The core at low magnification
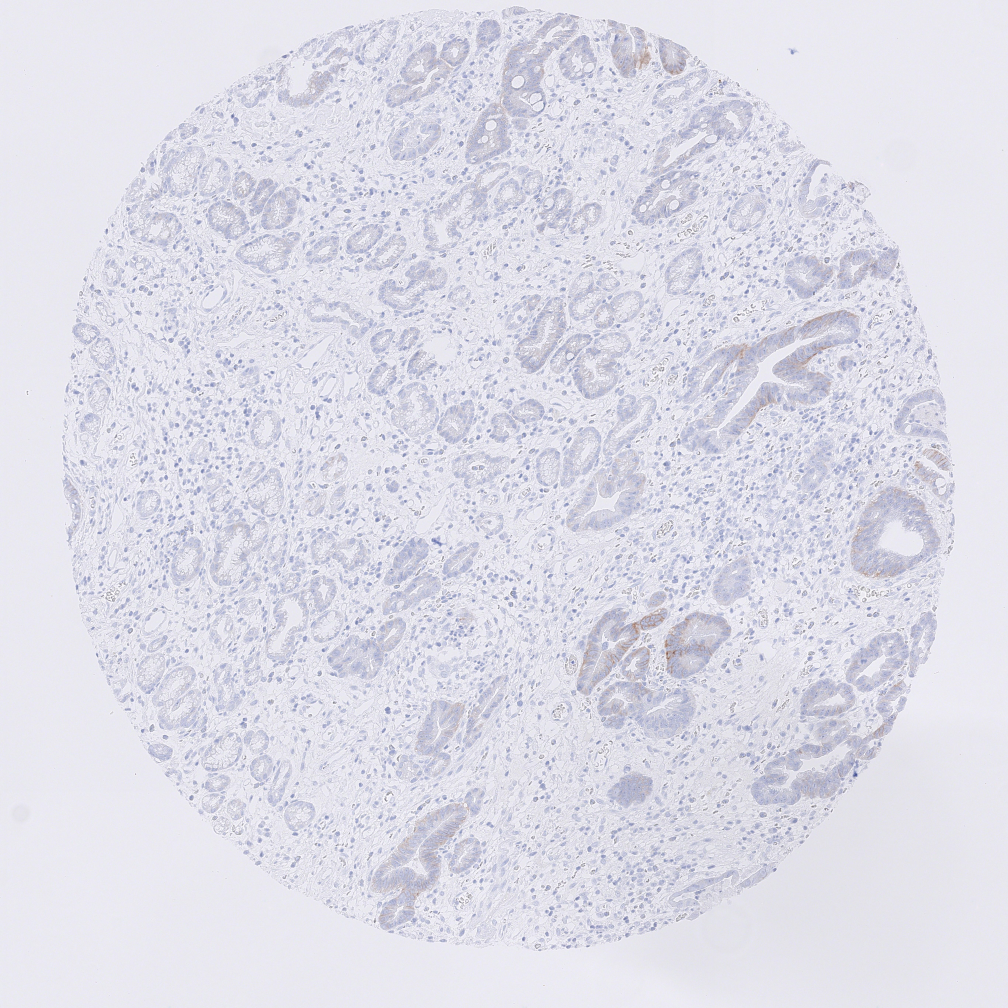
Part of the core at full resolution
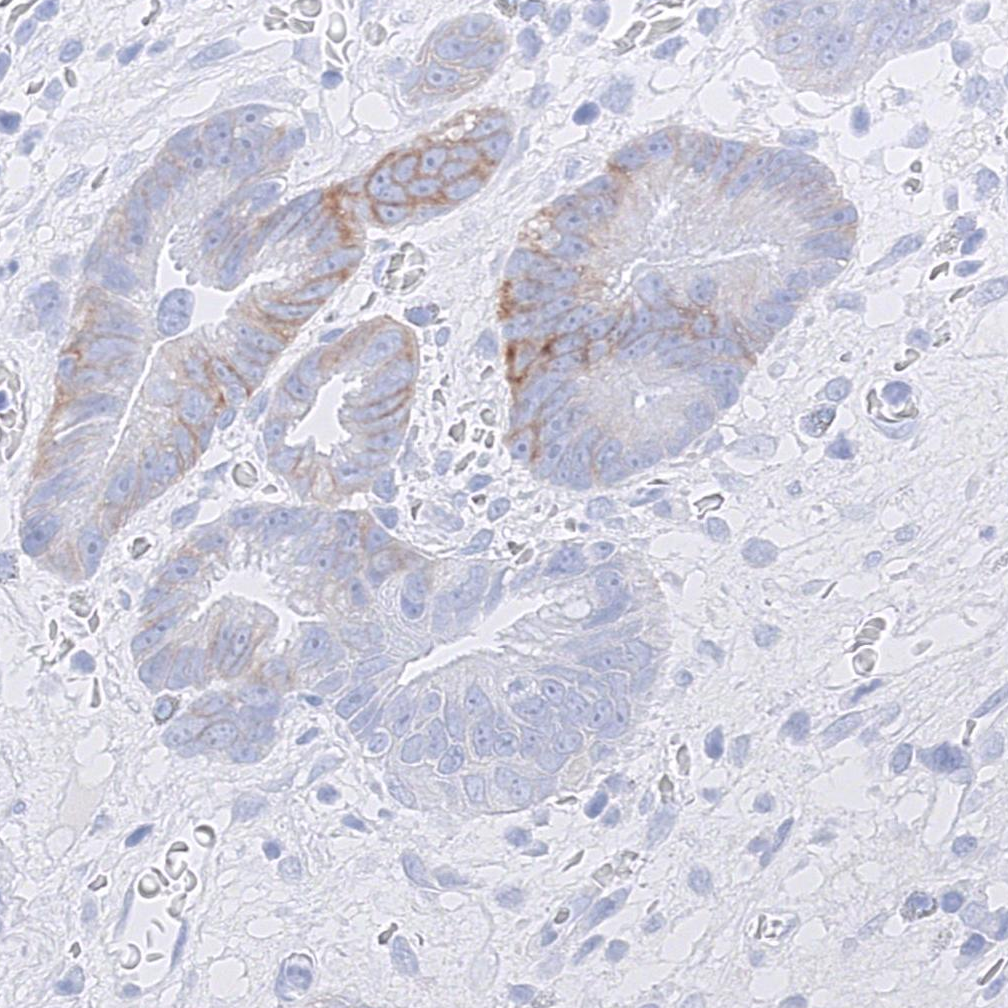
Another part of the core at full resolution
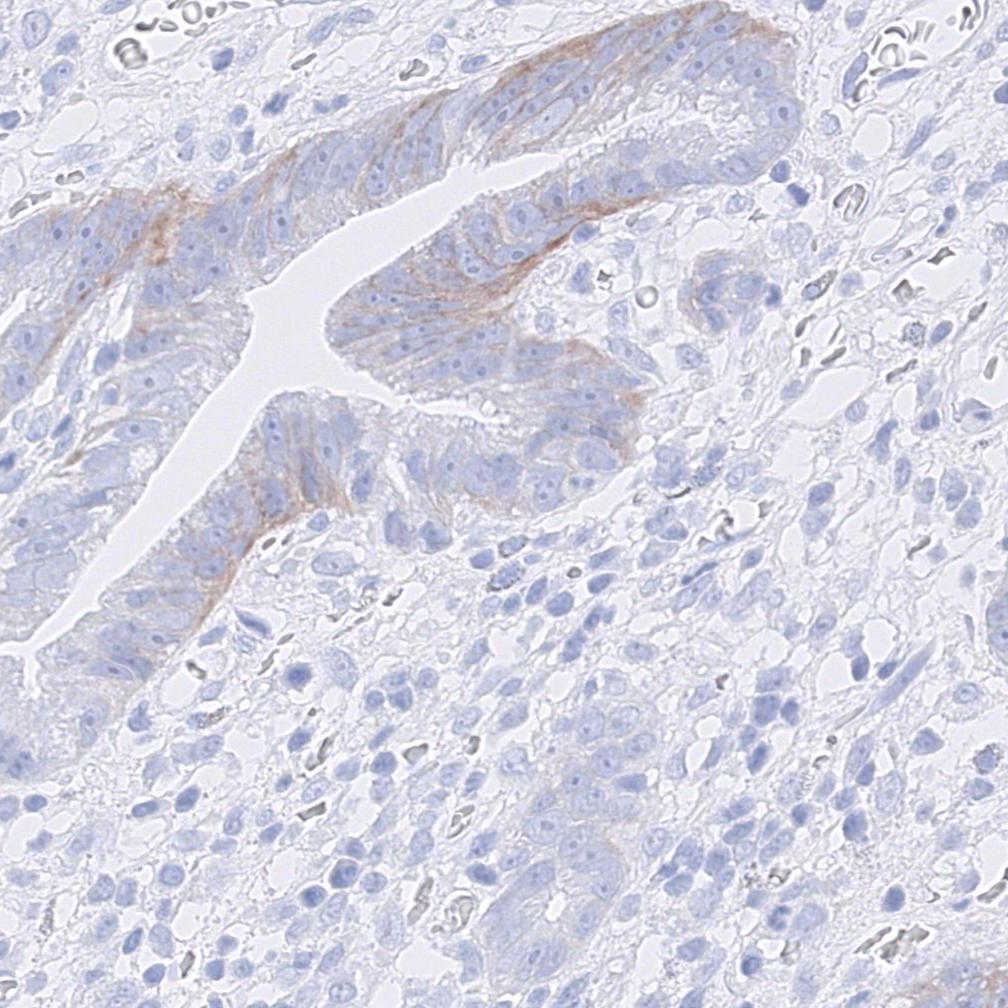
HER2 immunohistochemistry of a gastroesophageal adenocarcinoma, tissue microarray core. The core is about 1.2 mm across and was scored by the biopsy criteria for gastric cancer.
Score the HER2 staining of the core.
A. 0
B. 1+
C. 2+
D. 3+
B. 1+